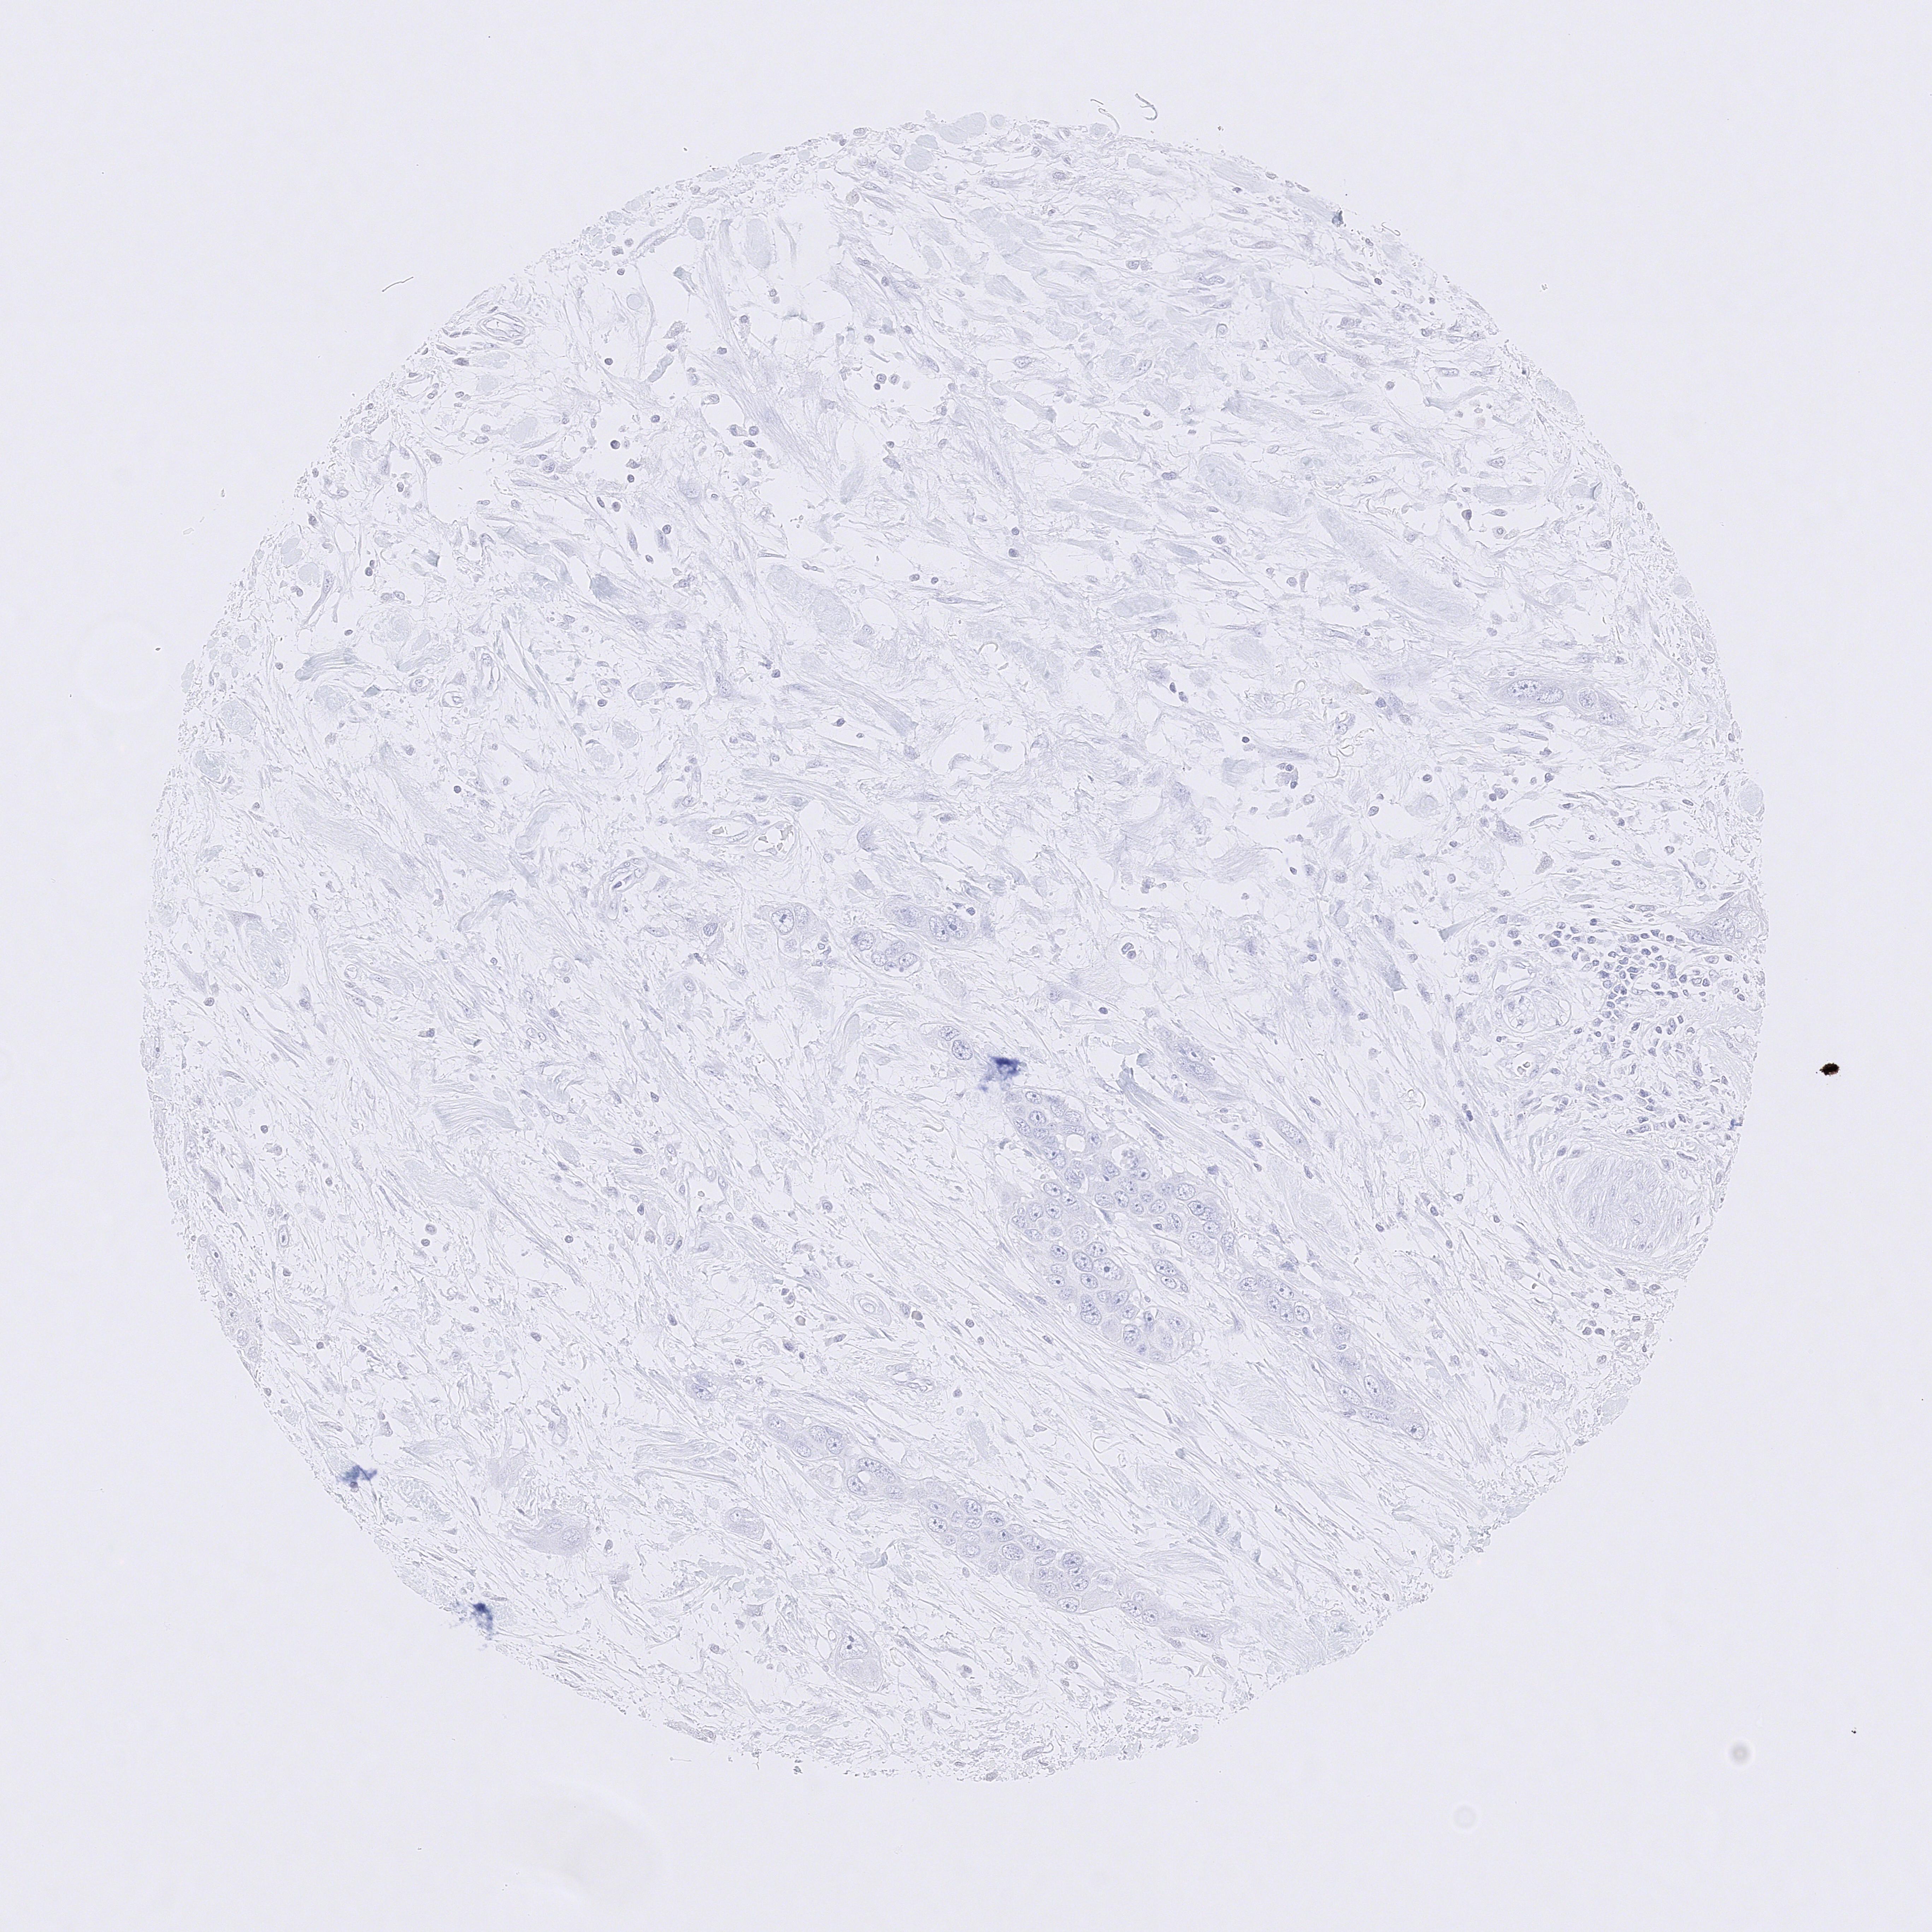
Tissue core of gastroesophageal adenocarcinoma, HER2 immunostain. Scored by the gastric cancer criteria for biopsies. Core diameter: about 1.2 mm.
HER2 score: 0 (negative).